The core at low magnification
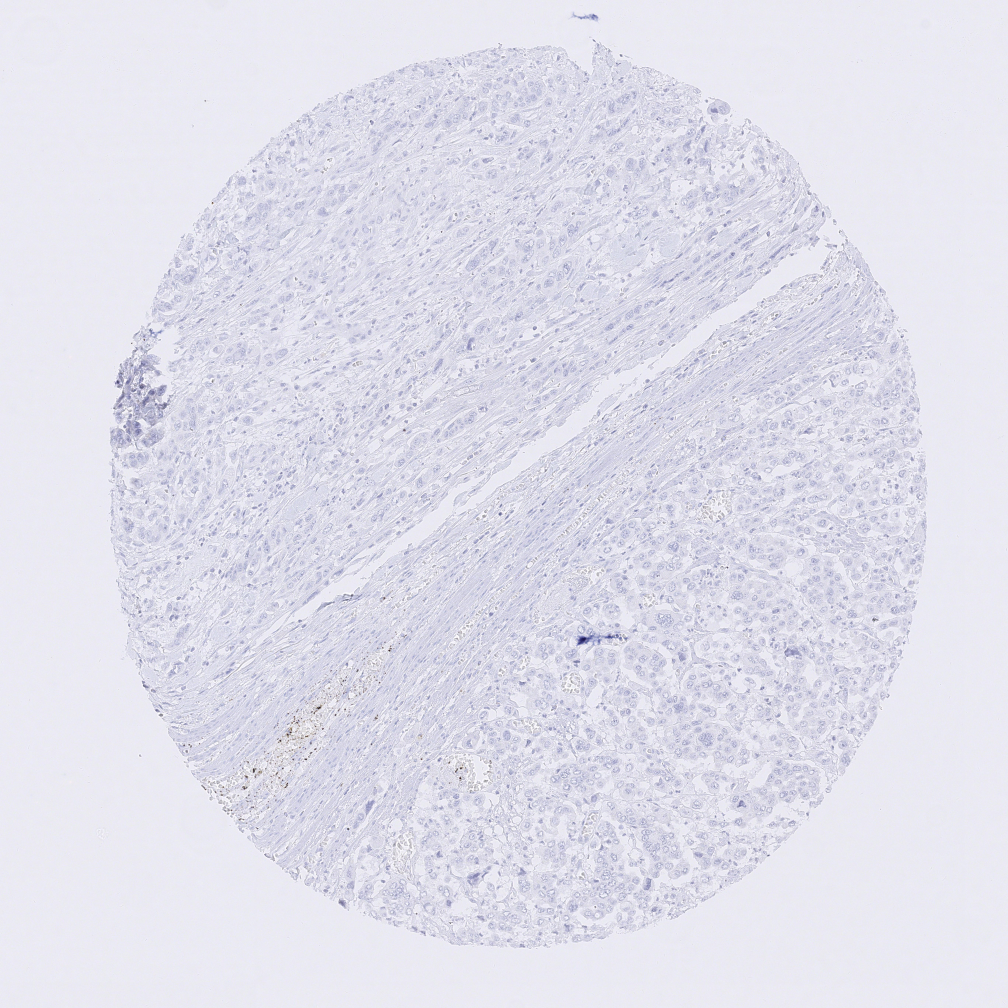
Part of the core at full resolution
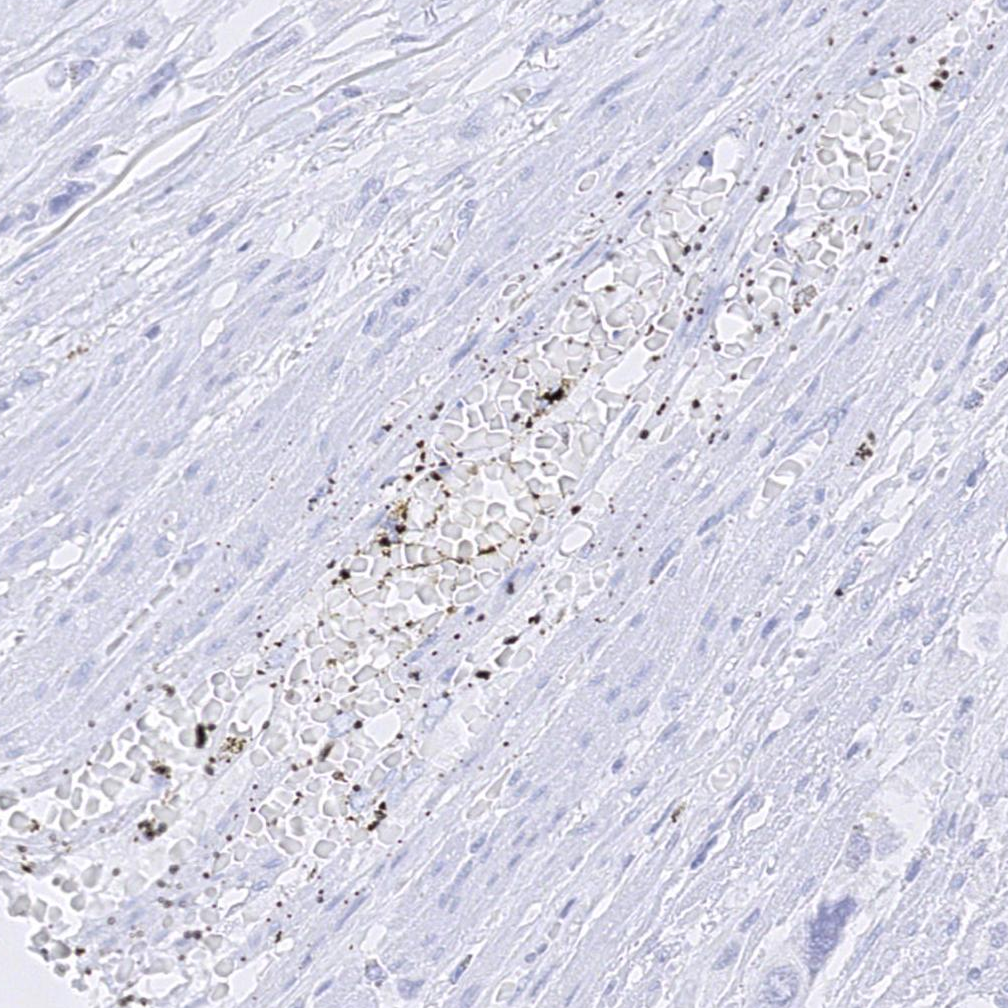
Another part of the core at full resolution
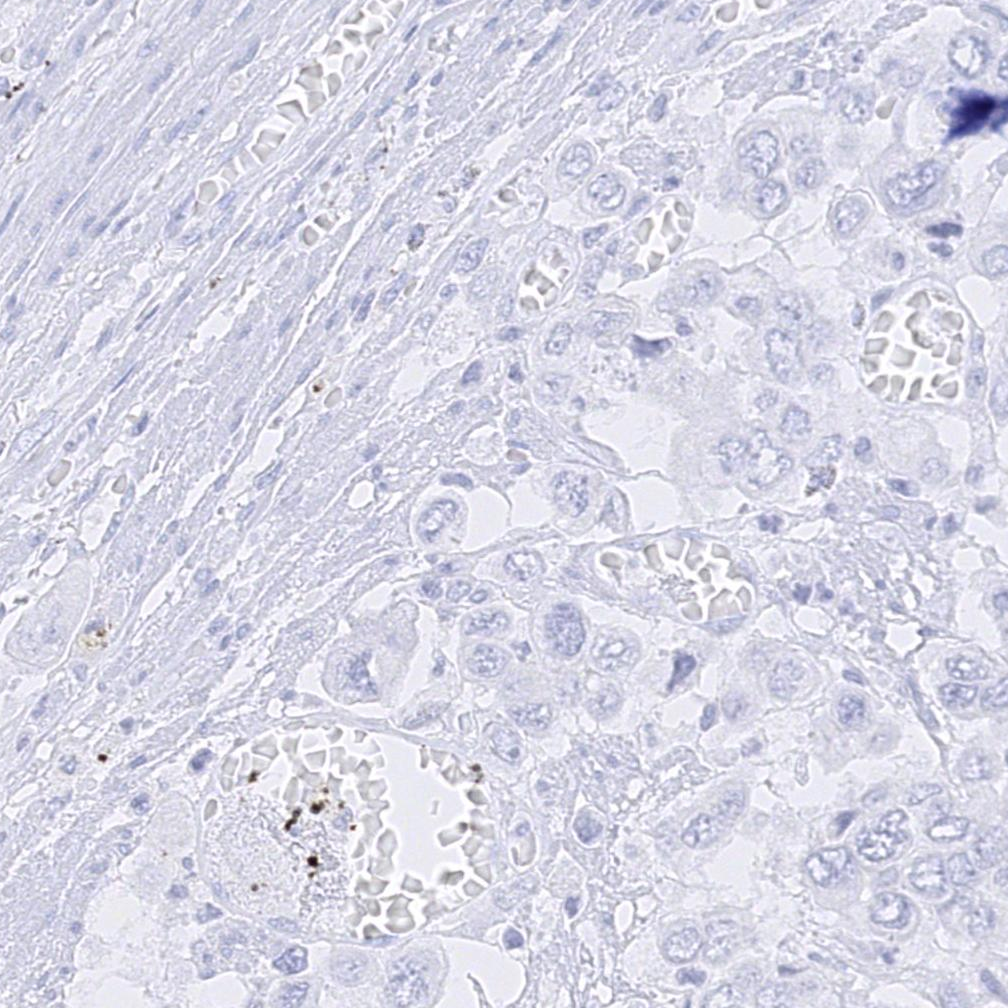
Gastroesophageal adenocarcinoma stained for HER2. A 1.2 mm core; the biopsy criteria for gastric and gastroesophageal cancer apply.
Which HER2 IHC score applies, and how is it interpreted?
Score 0, which is negative.